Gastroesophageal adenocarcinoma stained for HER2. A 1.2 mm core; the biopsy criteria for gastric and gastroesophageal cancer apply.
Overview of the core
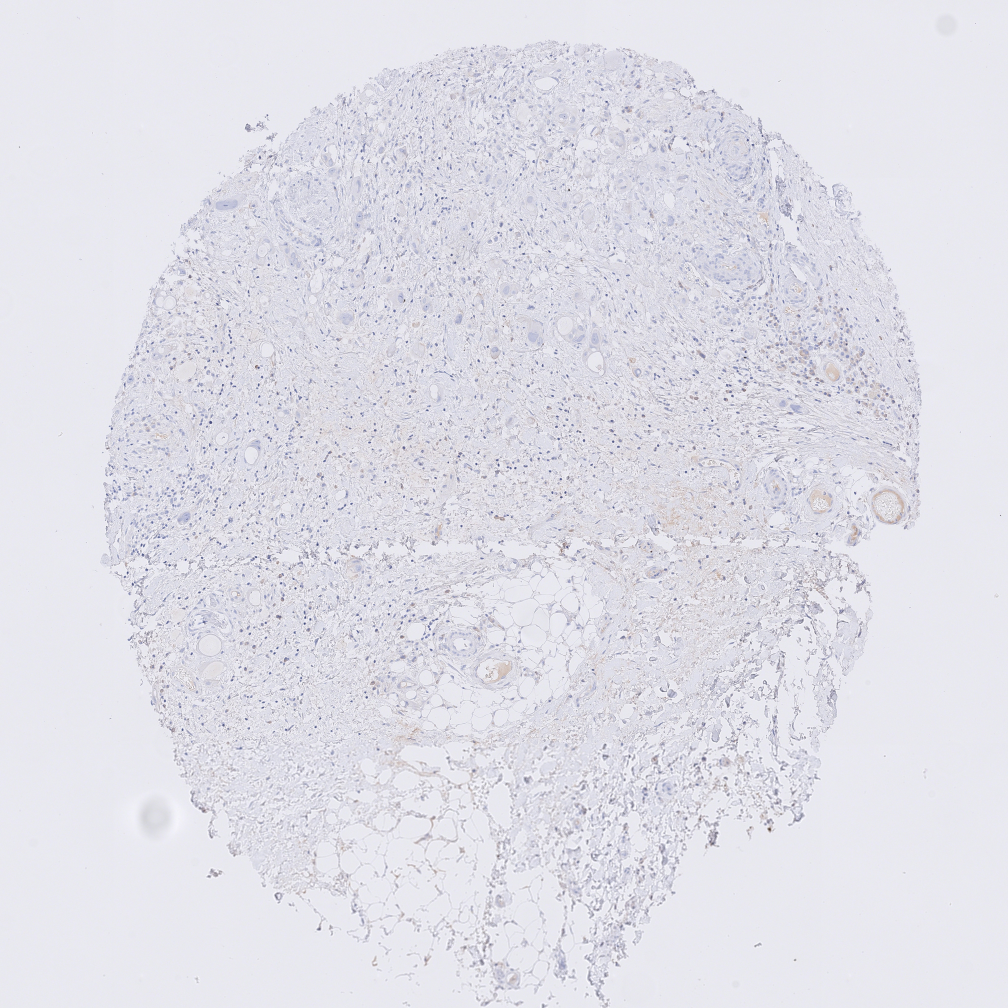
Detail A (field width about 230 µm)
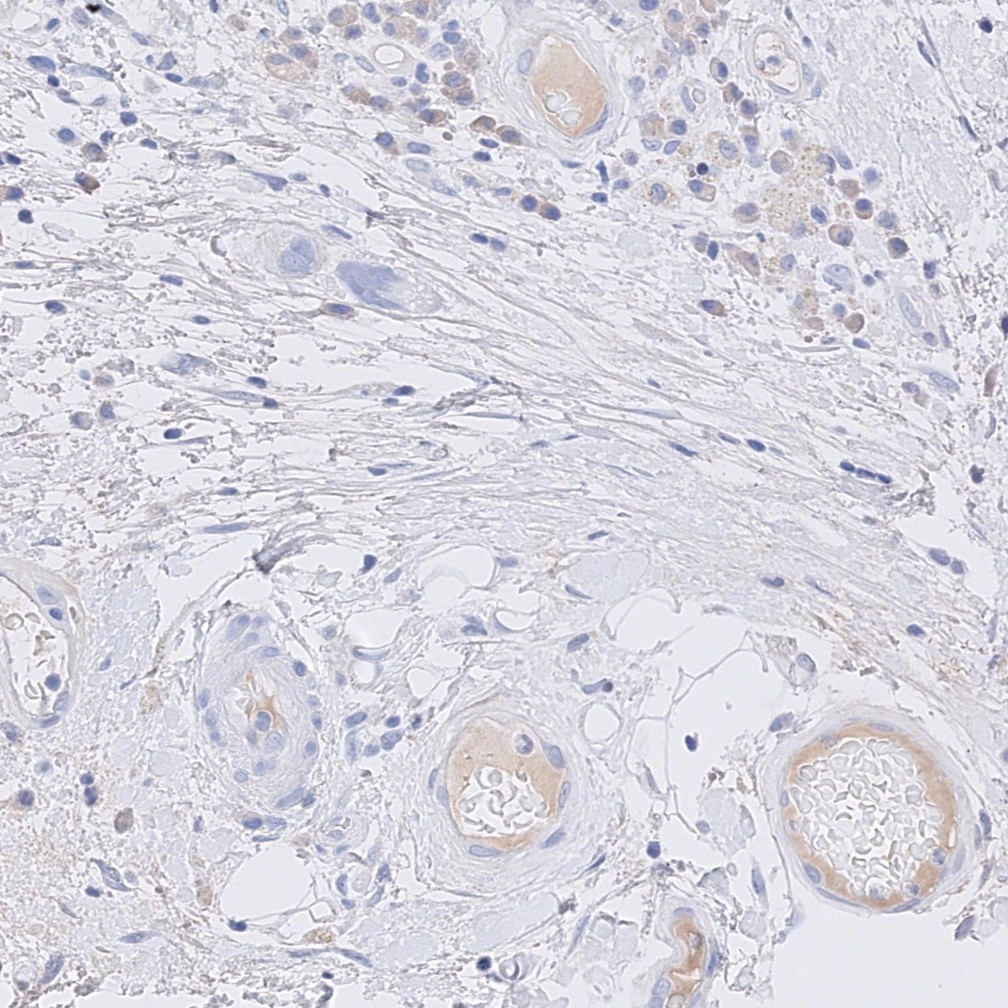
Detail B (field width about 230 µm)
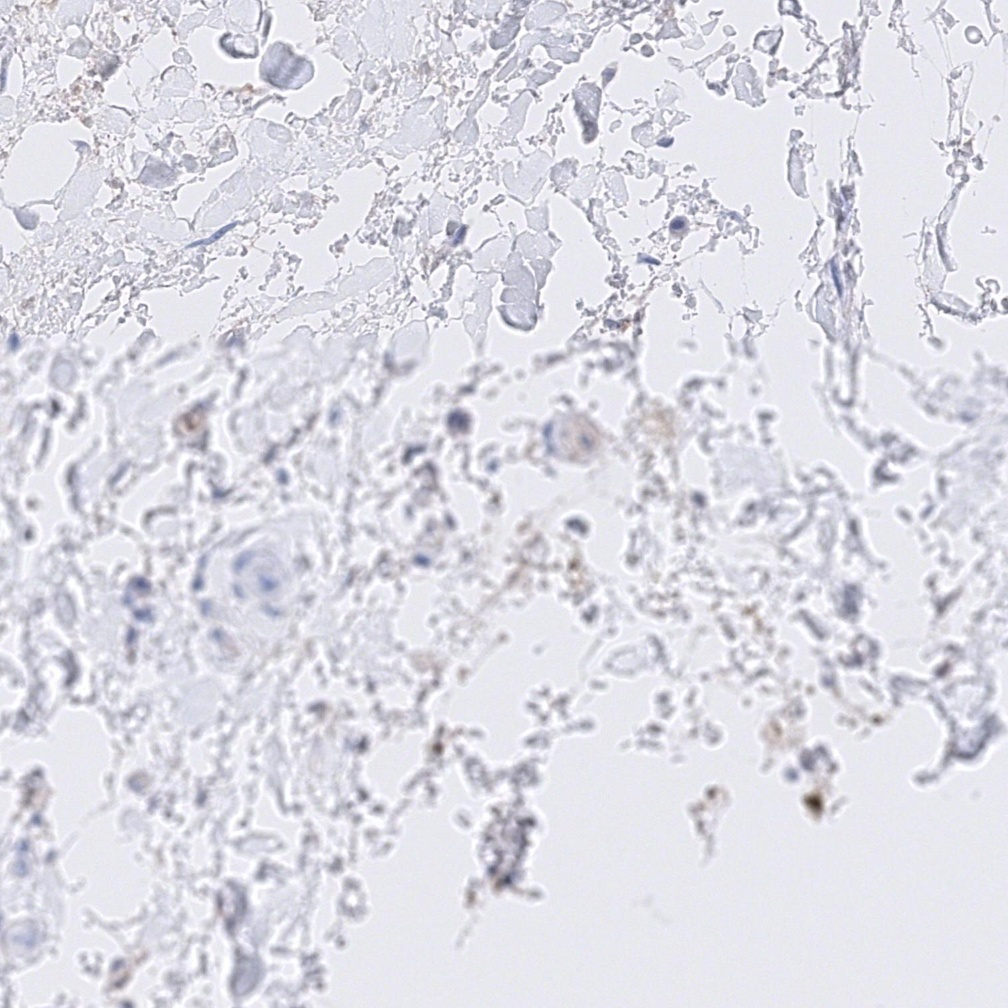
HER2 status: negative.